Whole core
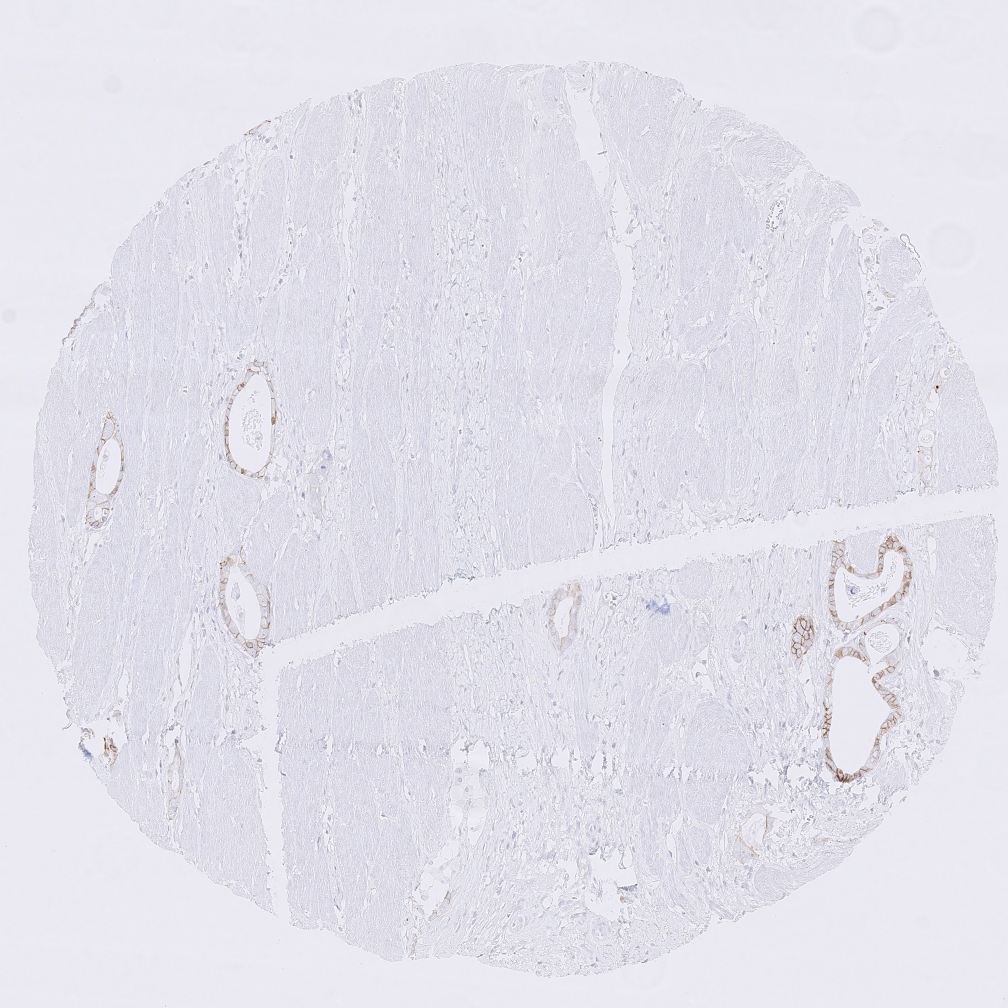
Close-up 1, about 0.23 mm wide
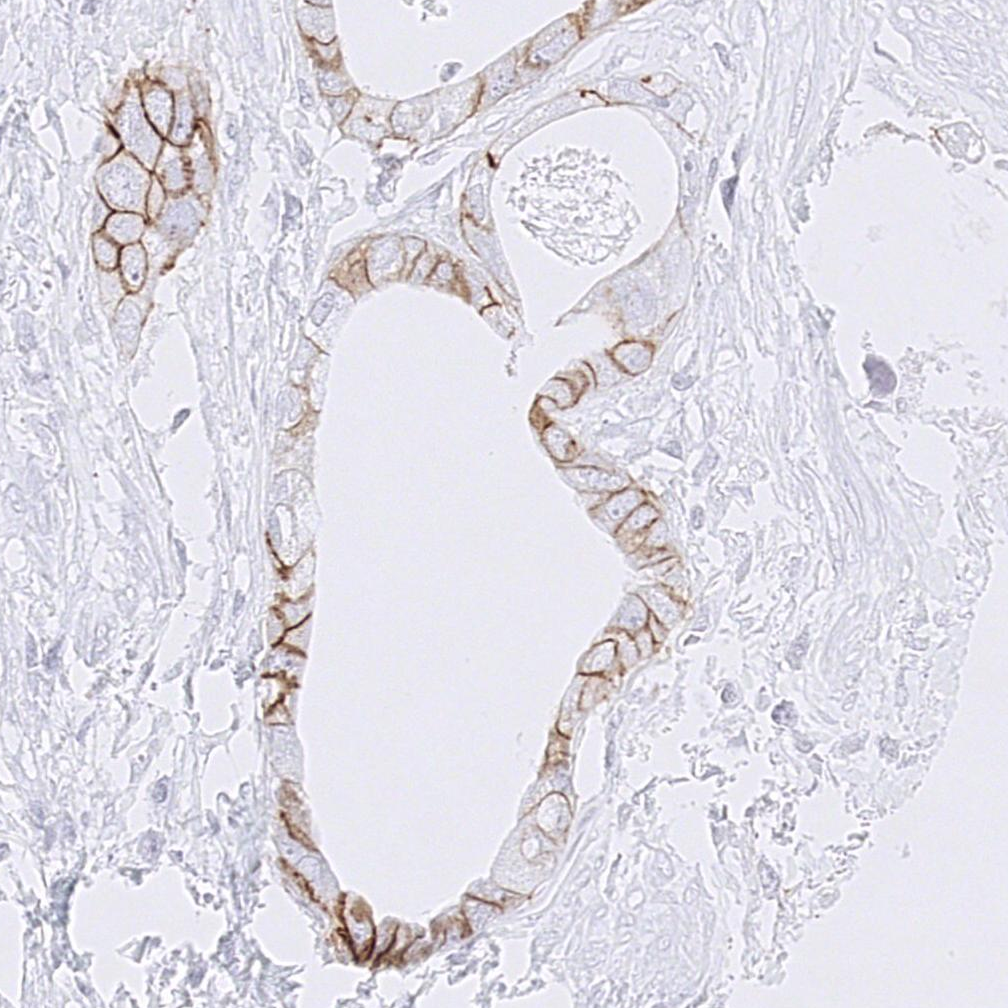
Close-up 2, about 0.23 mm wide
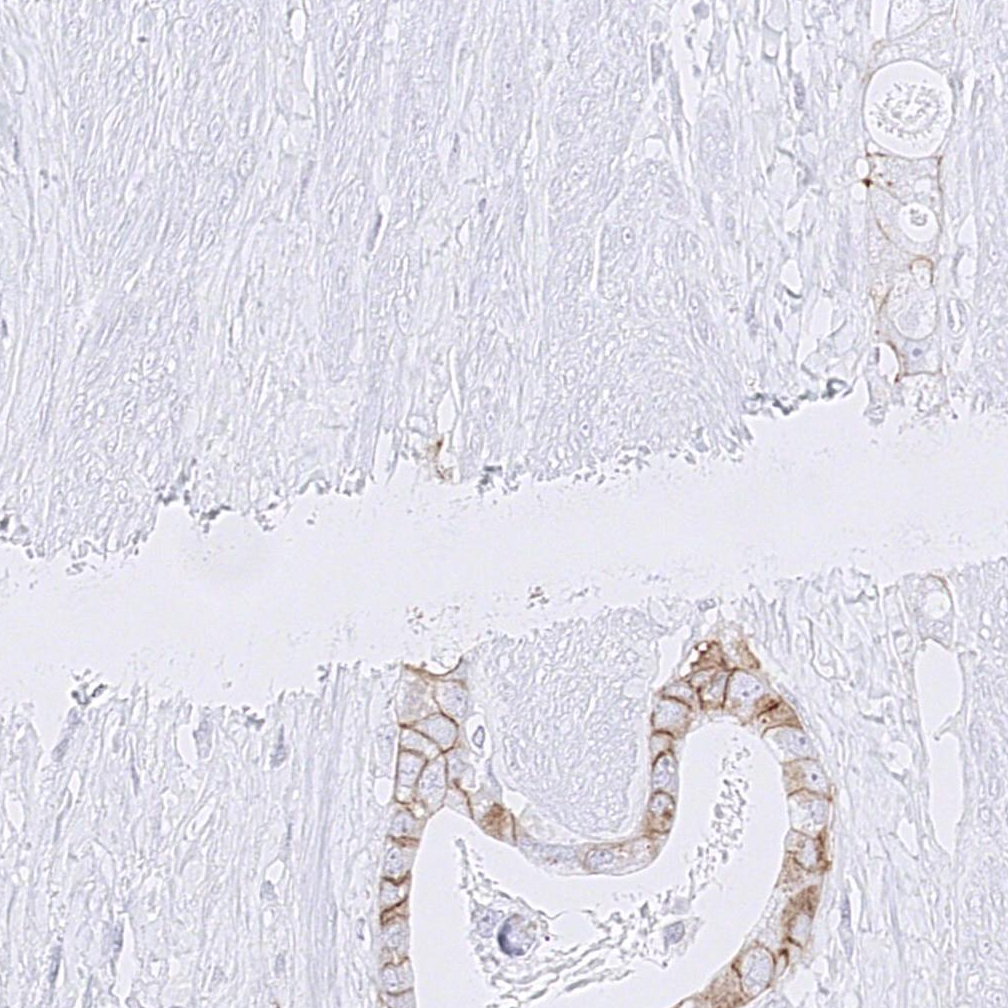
Tissue core of gastroesophageal adenocarcinoma, HER2 immunostain.
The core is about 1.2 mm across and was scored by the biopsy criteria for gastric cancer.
IHC score 2+, equivocal.
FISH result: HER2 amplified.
Final HER2 status: positive.